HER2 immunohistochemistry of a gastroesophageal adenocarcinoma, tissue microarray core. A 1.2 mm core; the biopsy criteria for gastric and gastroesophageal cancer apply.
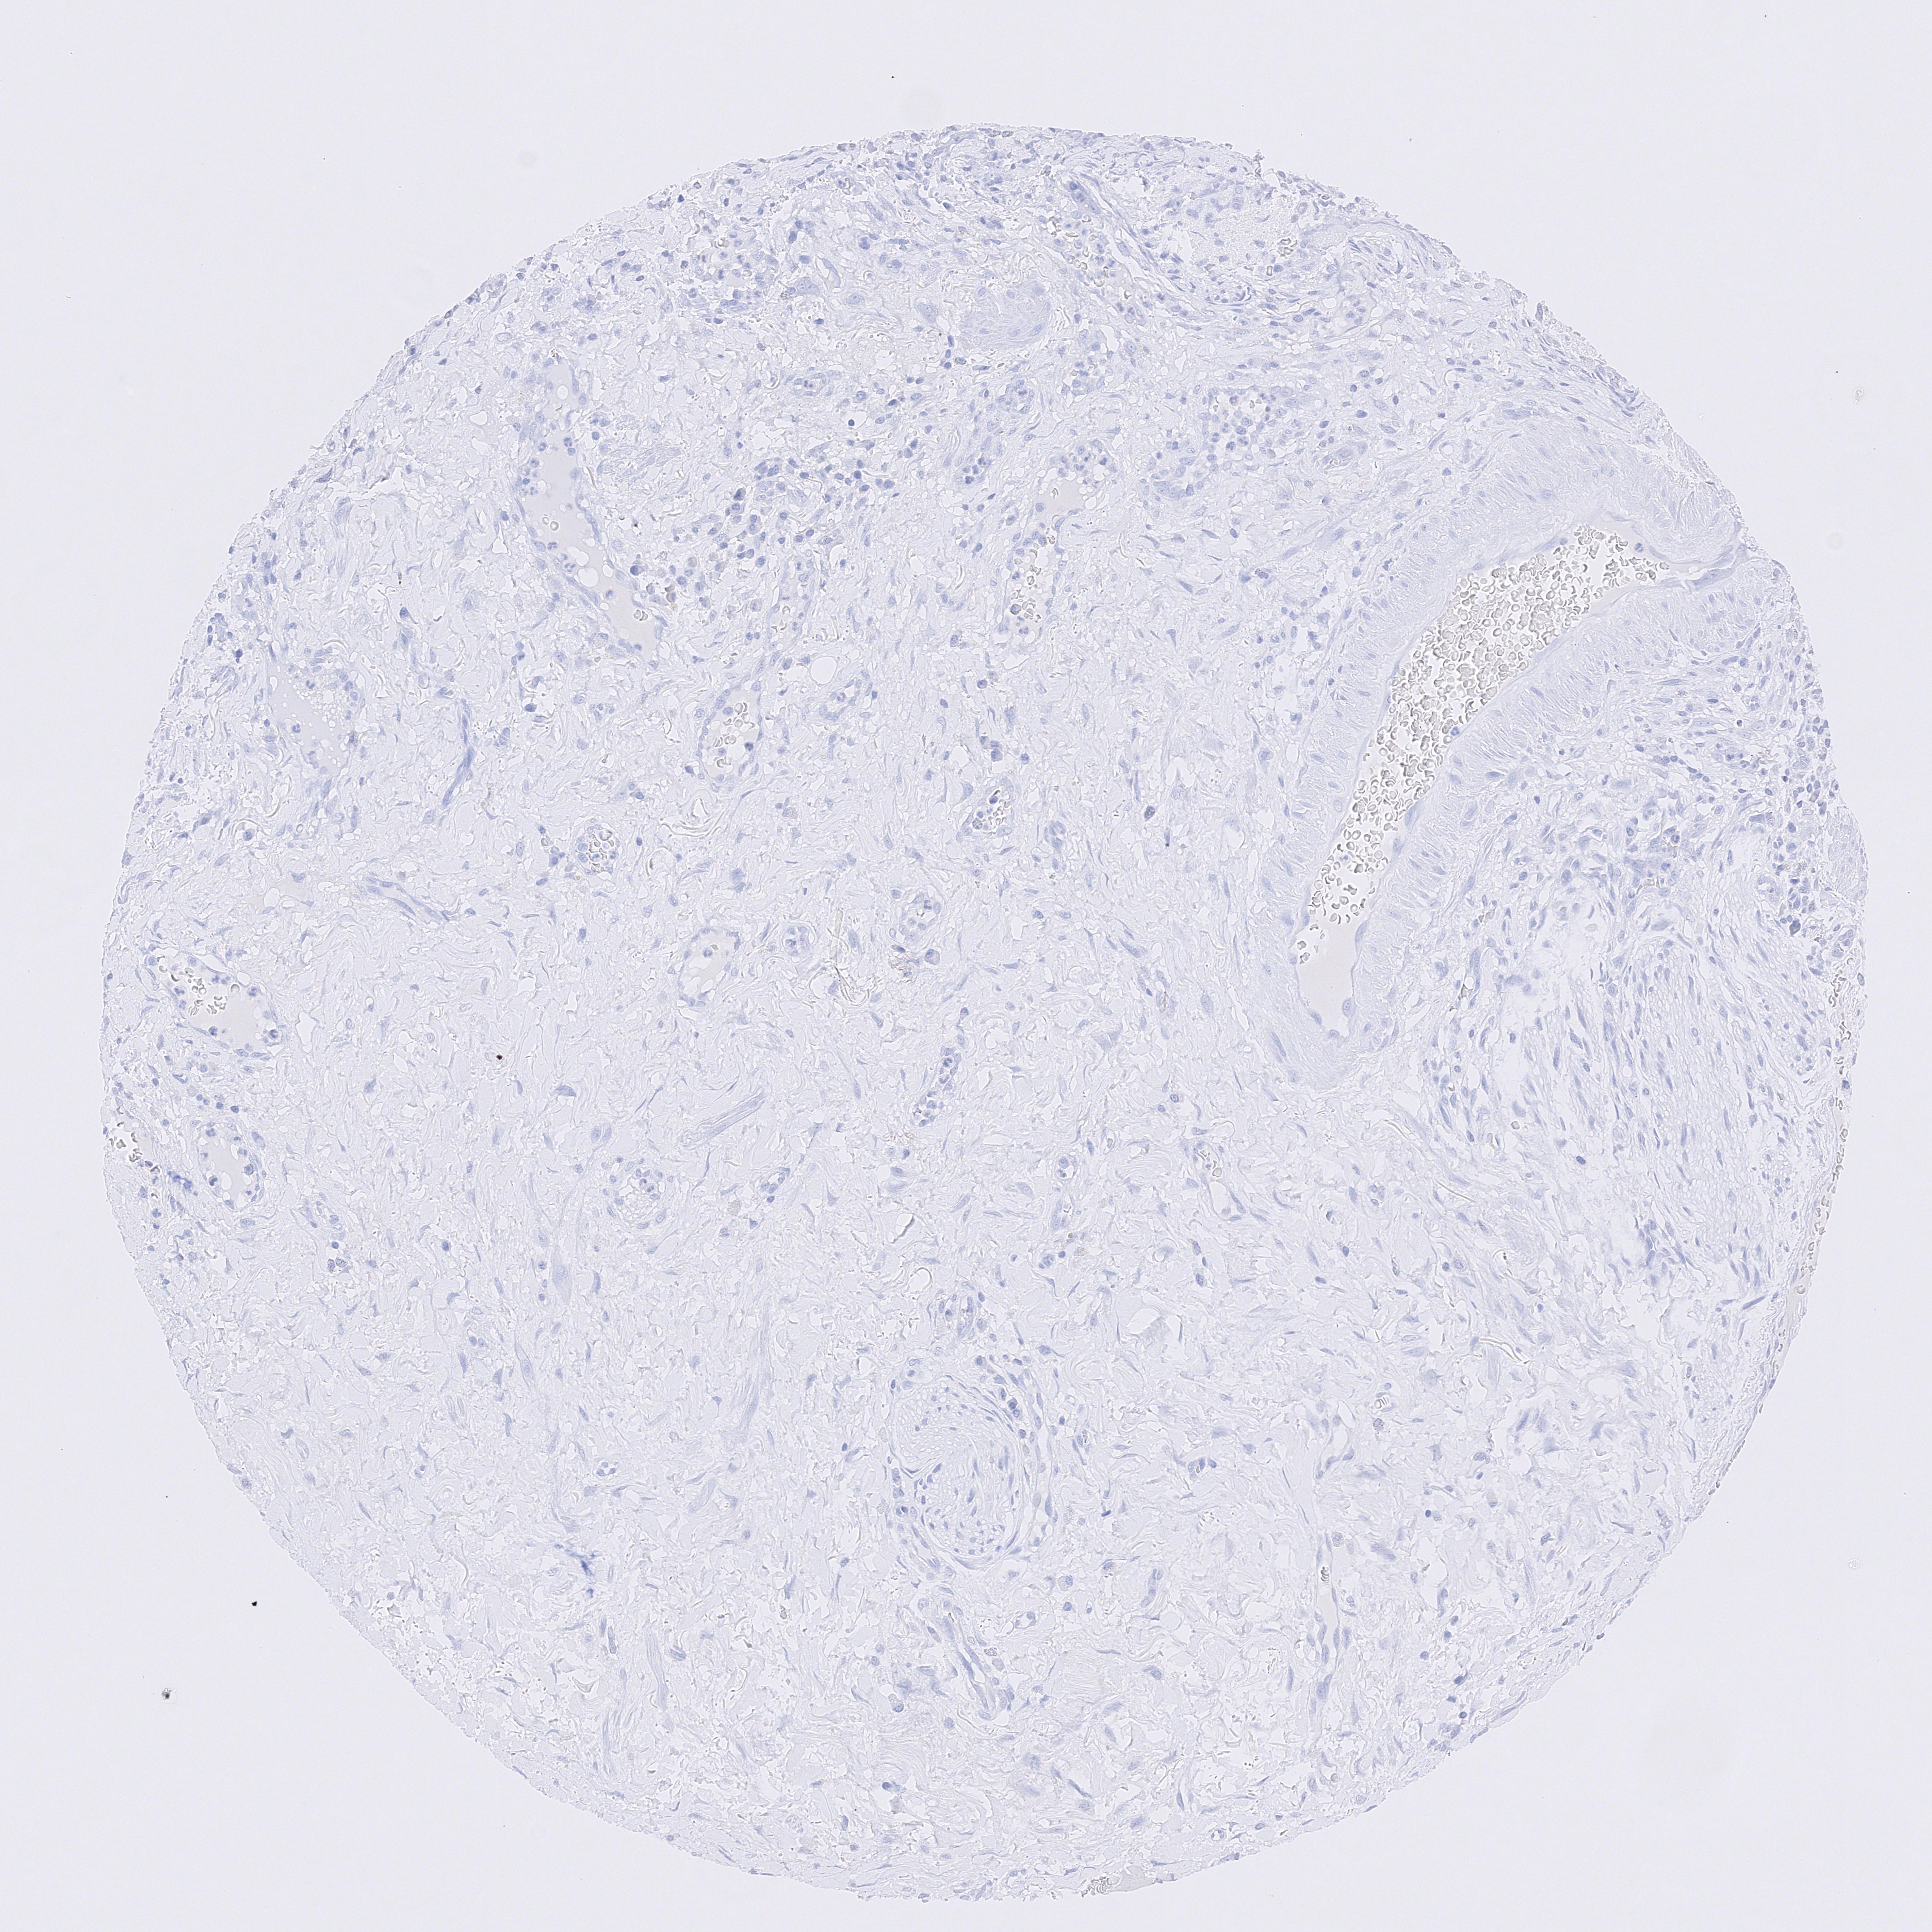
HER2 score: 0
Interpretation: negative